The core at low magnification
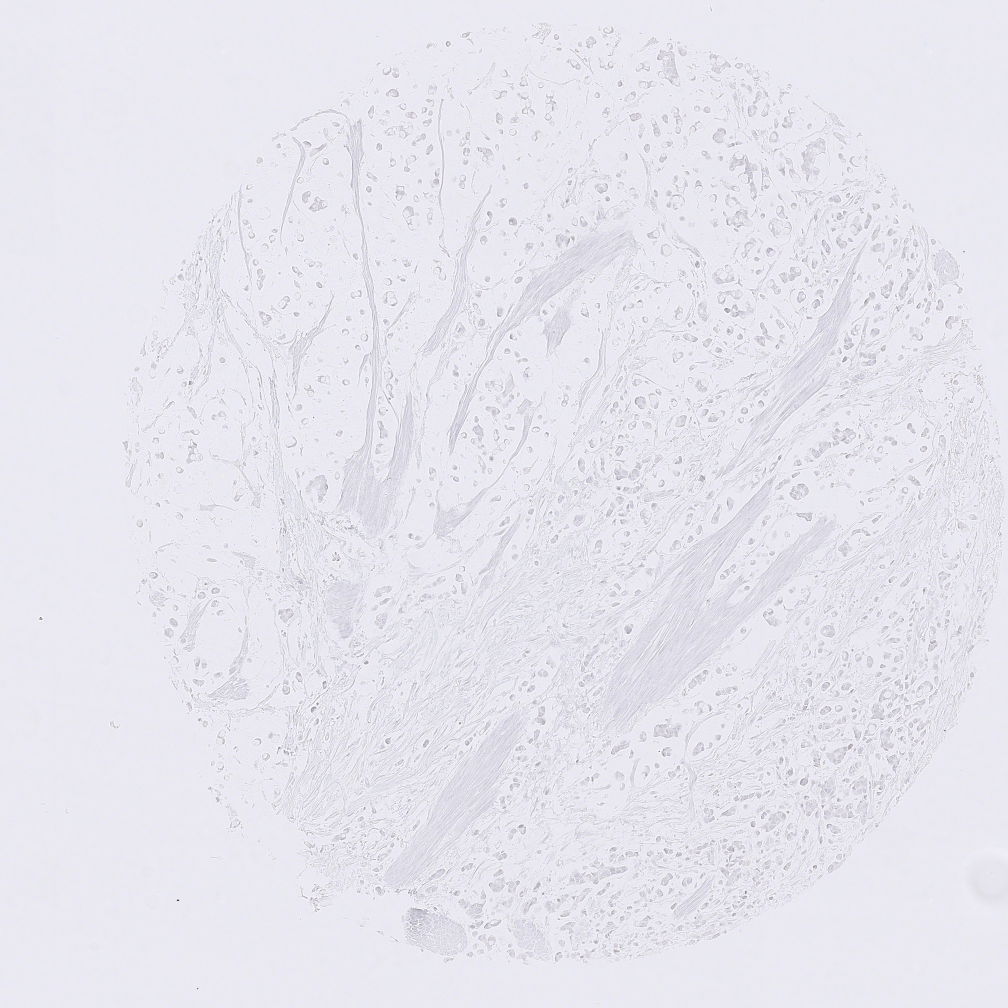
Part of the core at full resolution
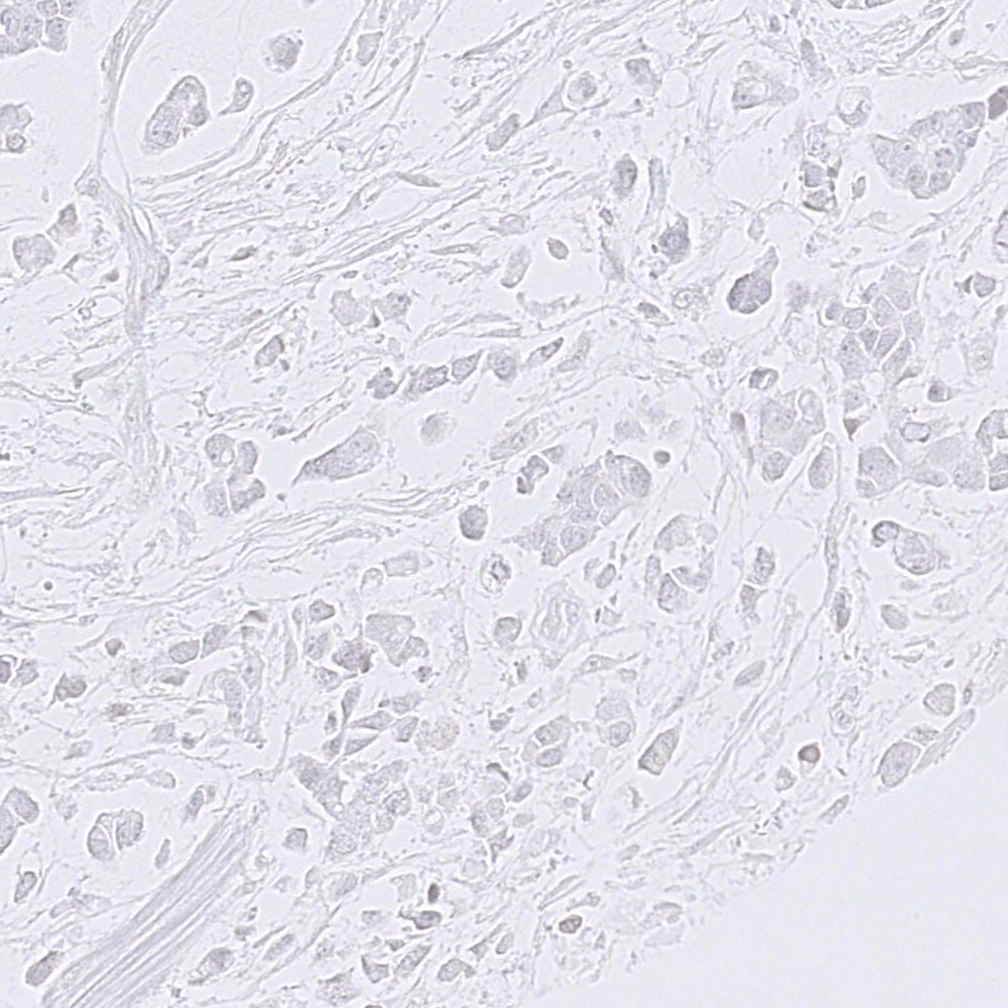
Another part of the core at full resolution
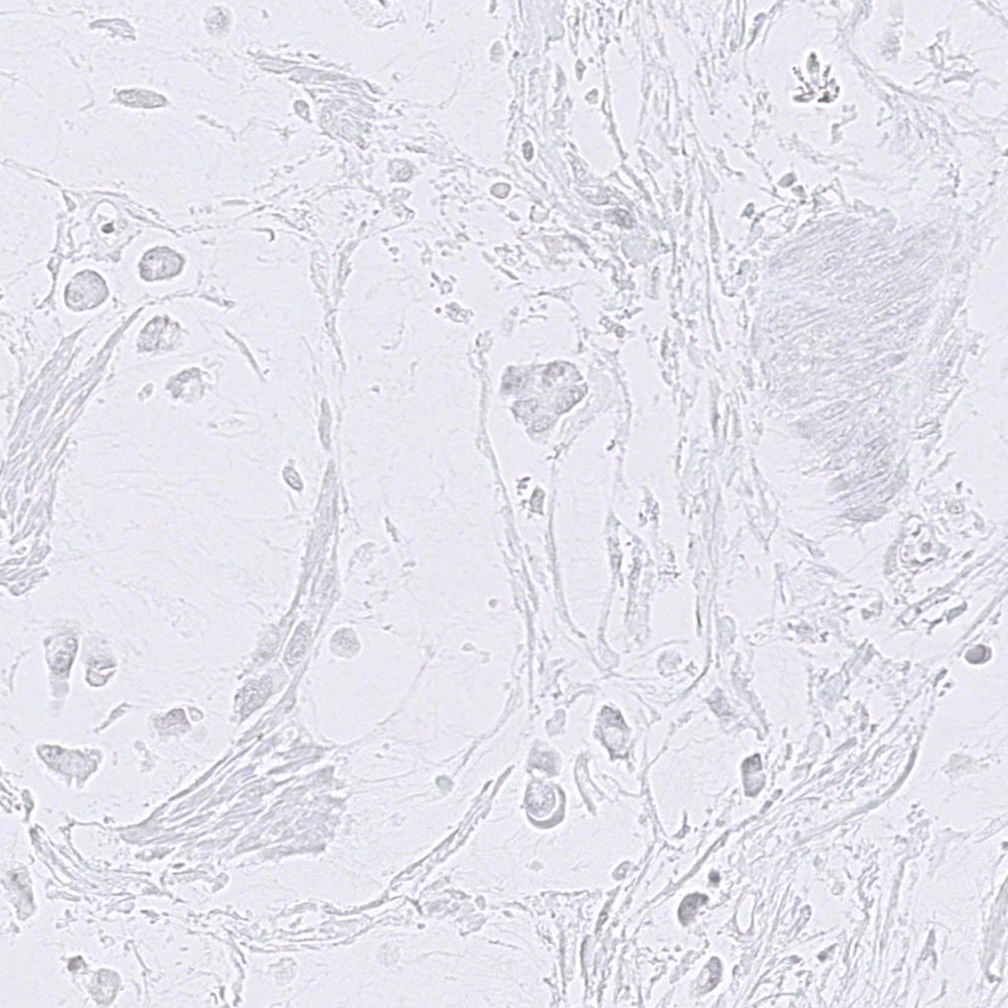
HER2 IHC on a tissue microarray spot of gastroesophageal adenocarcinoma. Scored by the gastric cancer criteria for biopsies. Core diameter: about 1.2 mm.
HER2 IHC score: 0 (negative).